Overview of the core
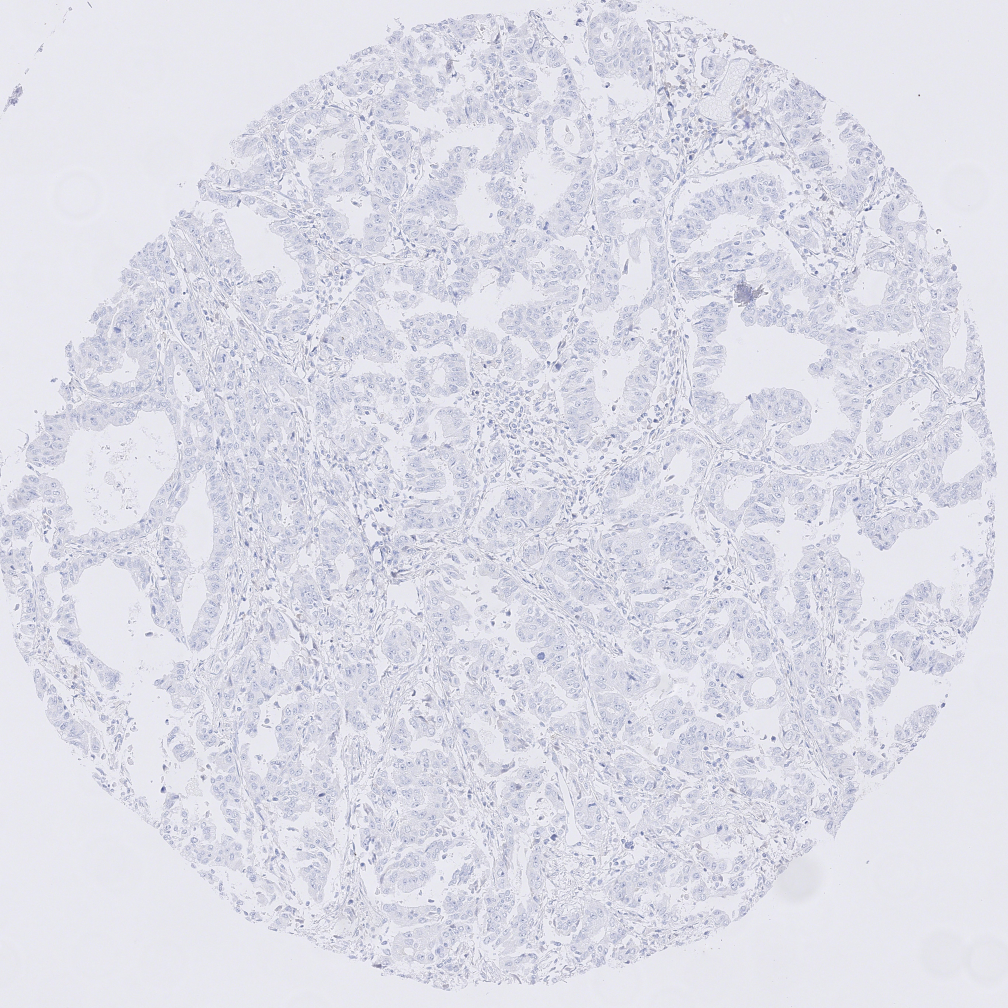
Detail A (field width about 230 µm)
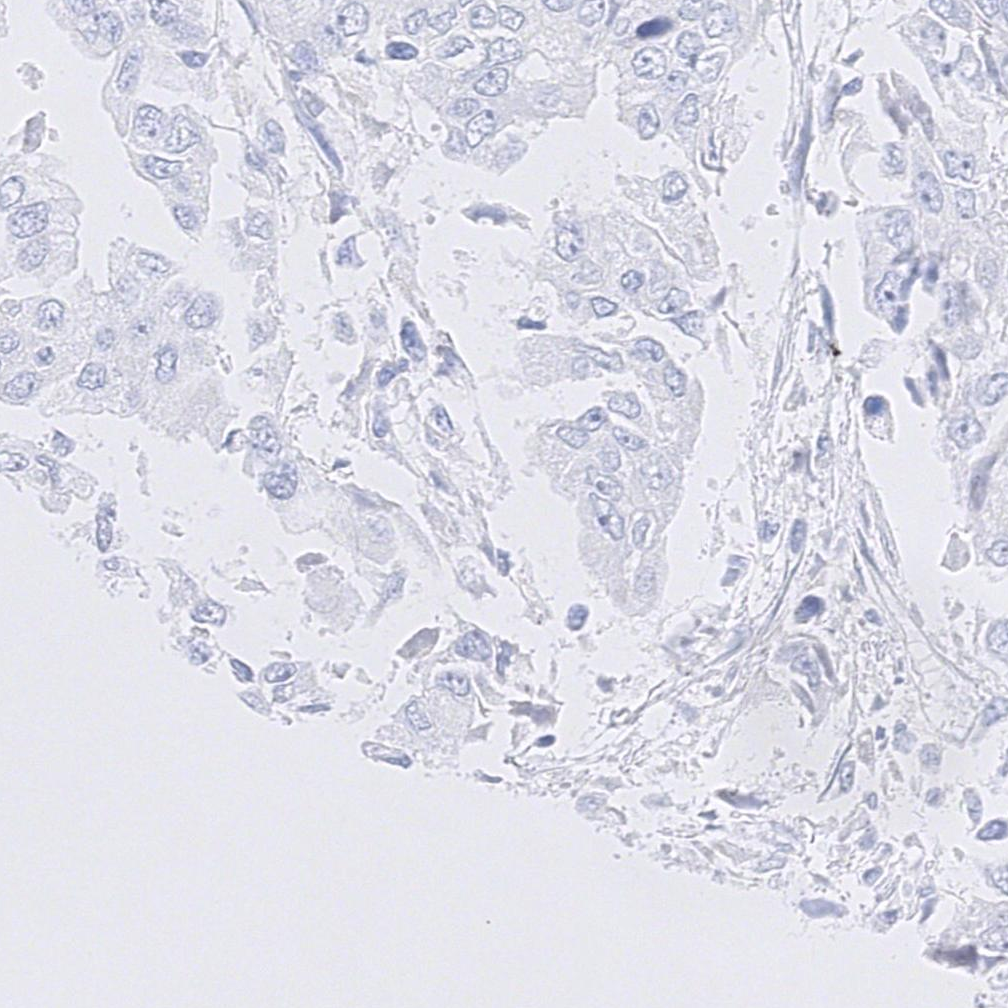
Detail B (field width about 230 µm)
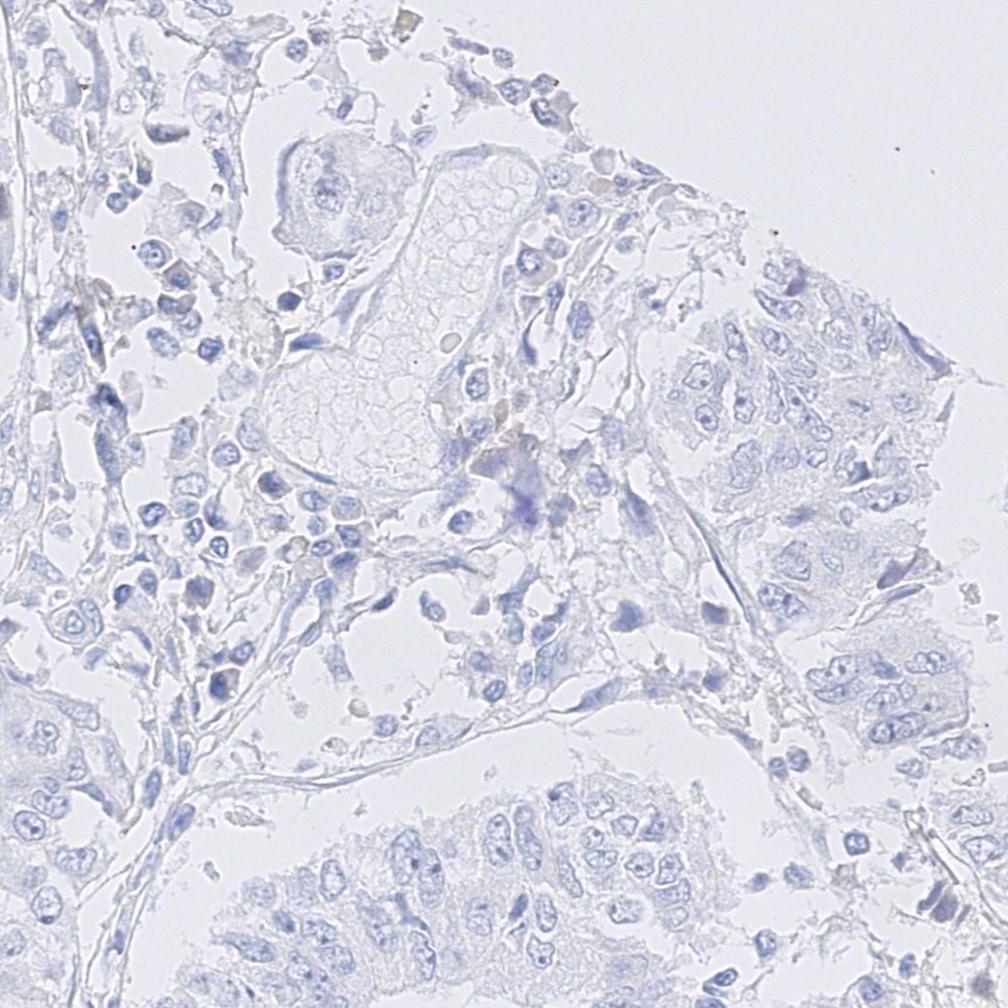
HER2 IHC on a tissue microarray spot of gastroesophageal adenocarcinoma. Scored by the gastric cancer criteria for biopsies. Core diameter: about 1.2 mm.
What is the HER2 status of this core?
This core's HER2 status is negative.